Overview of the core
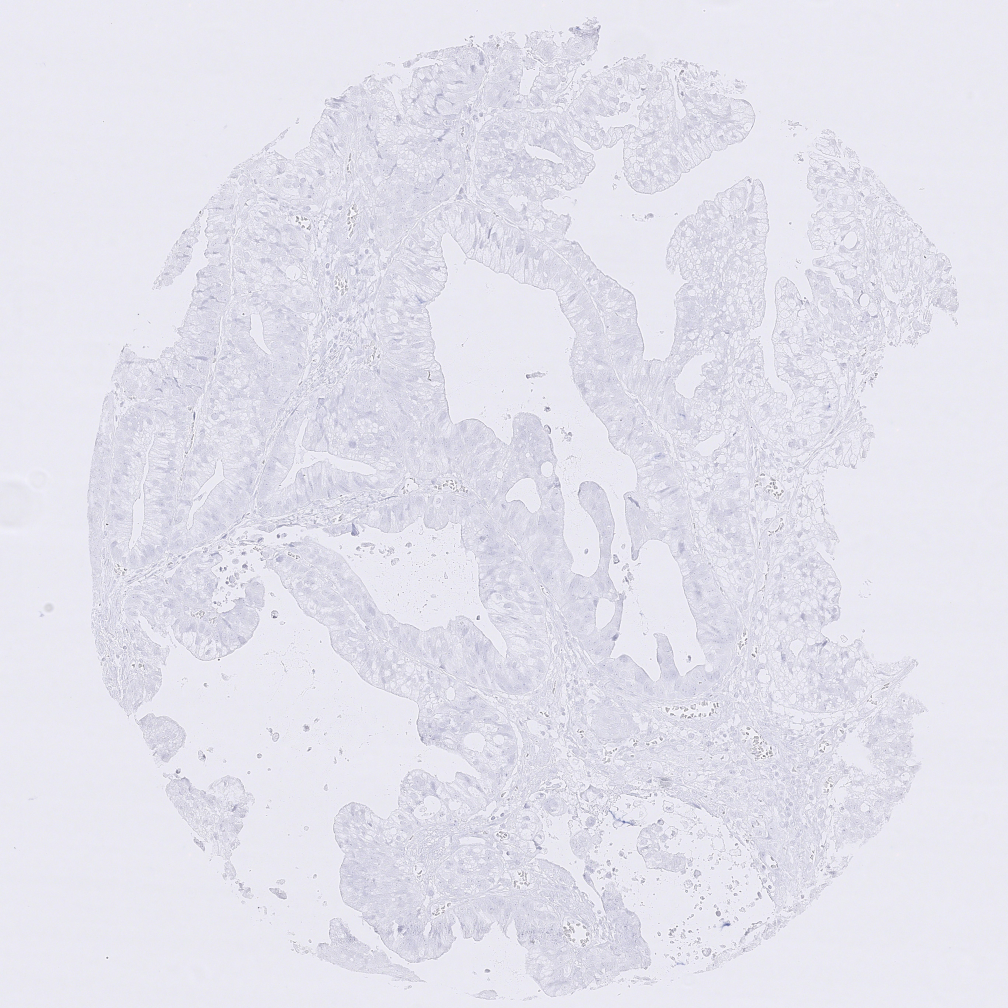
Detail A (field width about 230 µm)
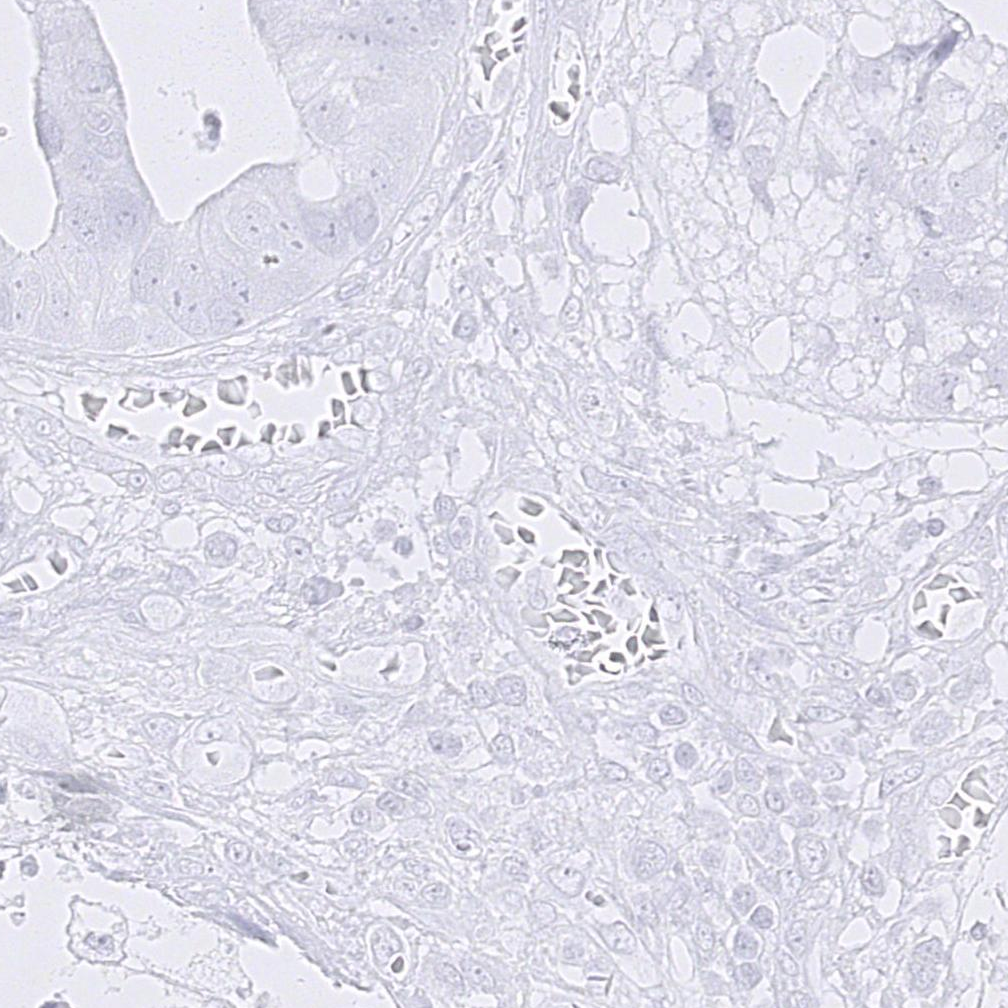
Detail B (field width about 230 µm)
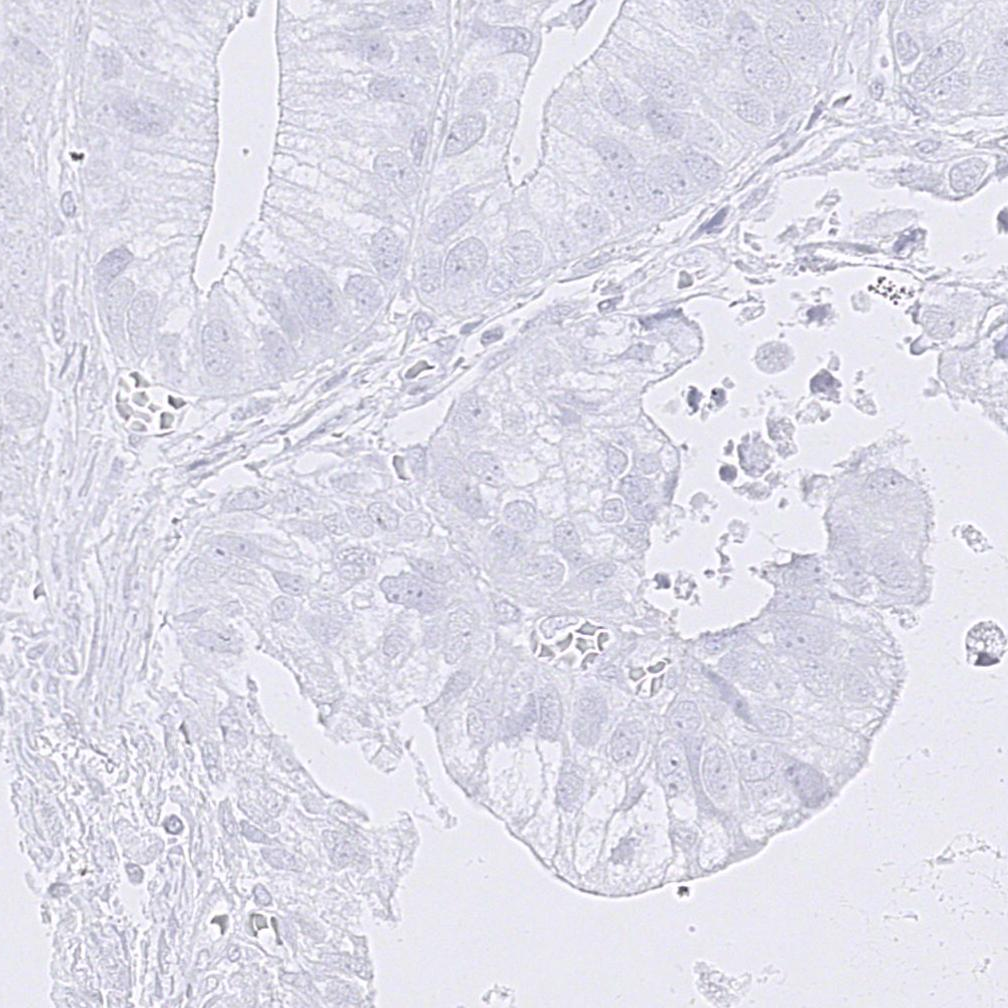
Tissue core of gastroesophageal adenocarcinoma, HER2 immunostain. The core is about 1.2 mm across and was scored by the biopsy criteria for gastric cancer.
HER2 IHC score: 0
Interpretation: negative